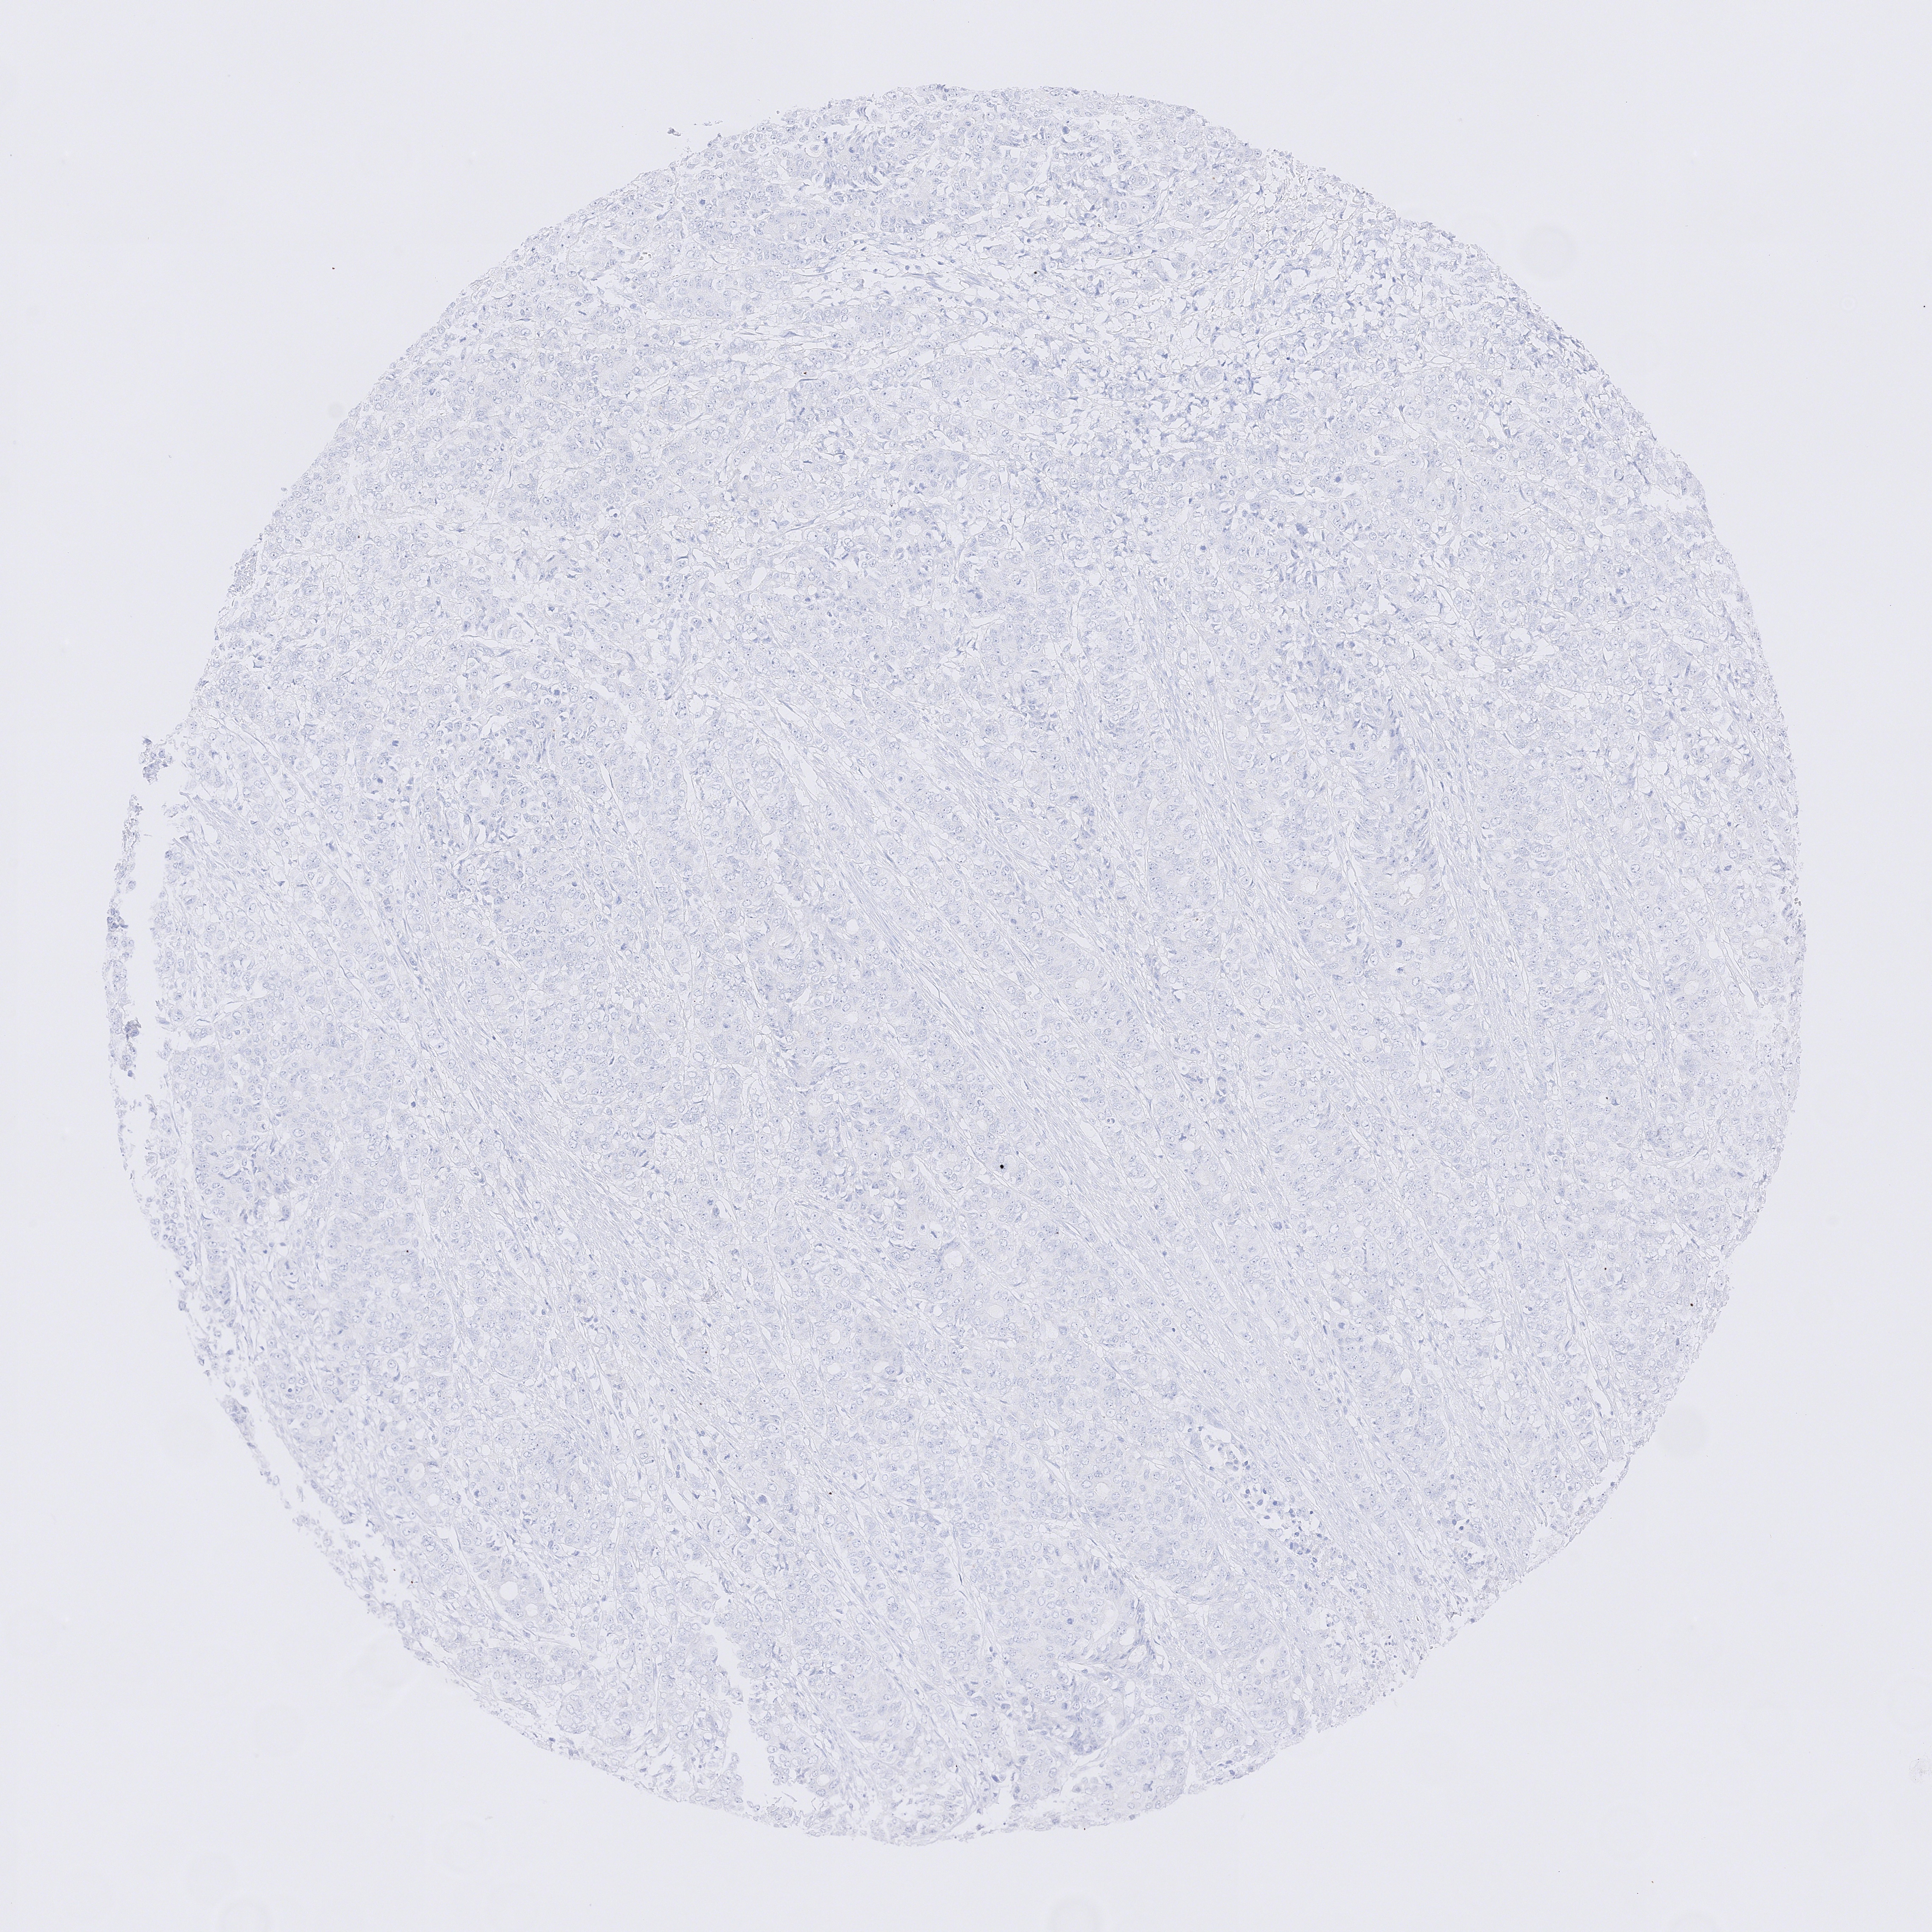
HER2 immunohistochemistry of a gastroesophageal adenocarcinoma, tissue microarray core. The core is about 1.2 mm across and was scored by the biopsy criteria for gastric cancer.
HER2 status: negative.